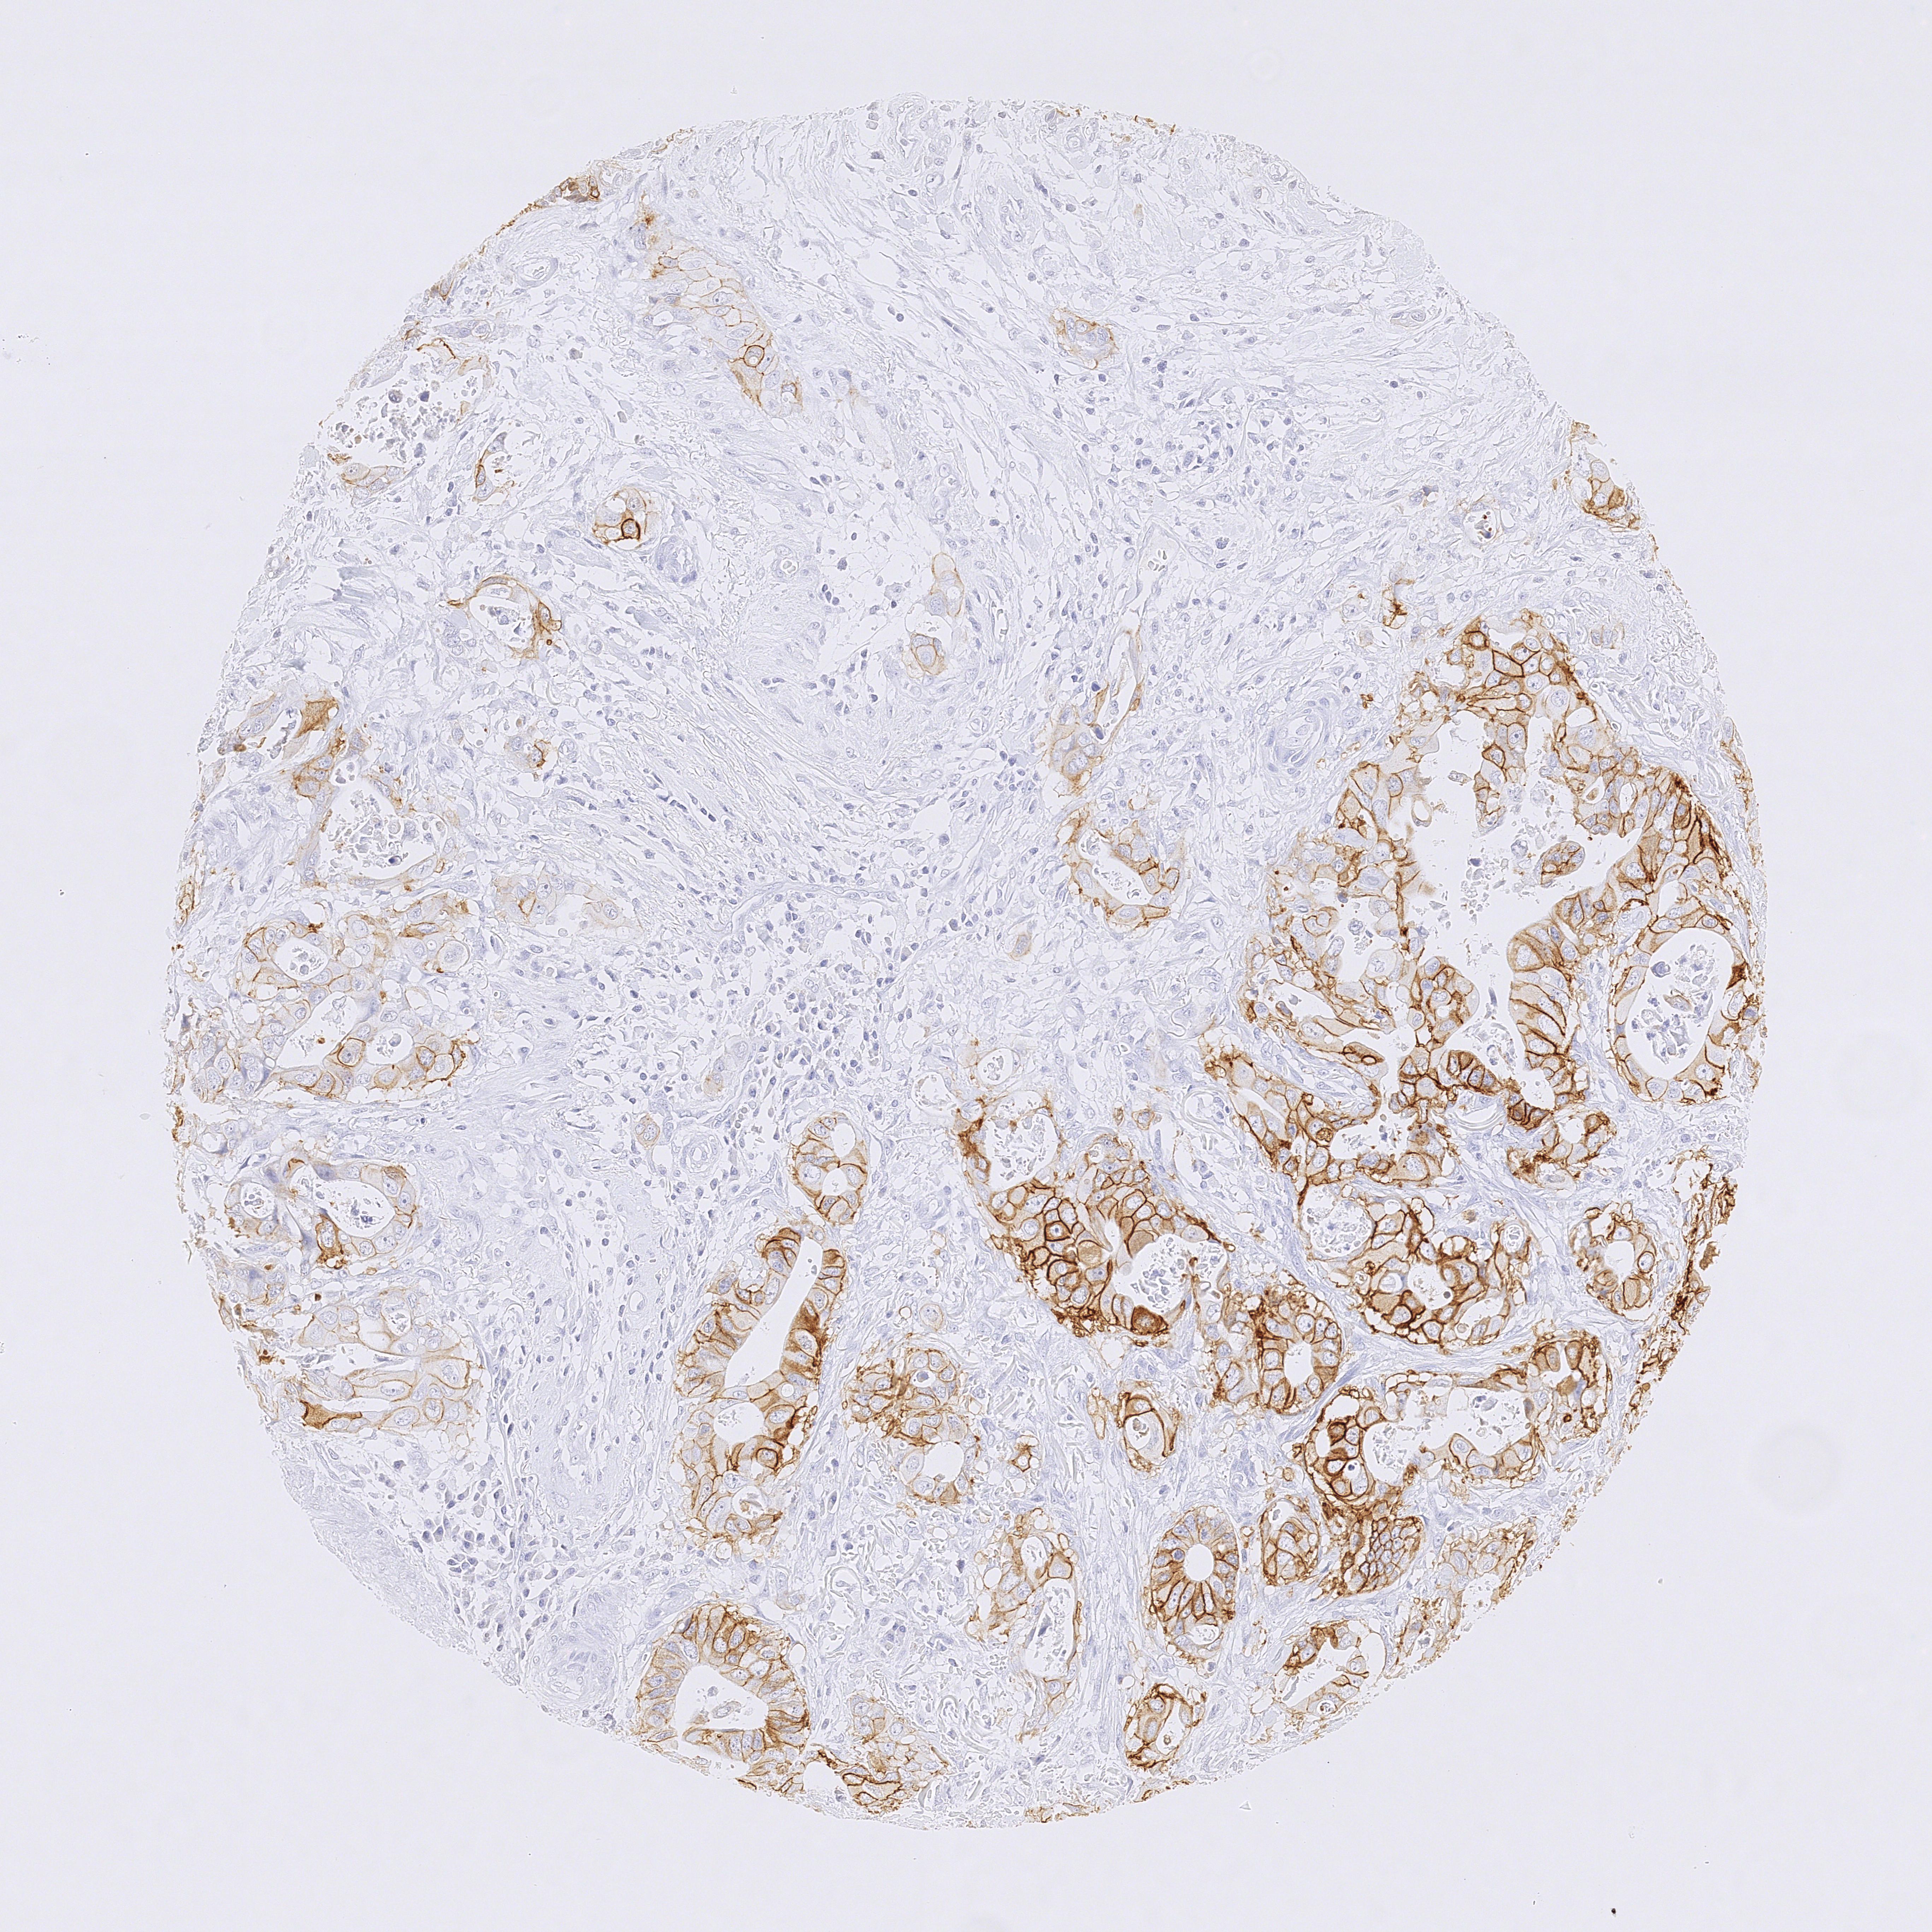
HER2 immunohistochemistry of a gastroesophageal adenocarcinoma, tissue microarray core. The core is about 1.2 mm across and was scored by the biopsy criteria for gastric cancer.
{"her2_ihc_score": "3+", "interpretation": "positive"}